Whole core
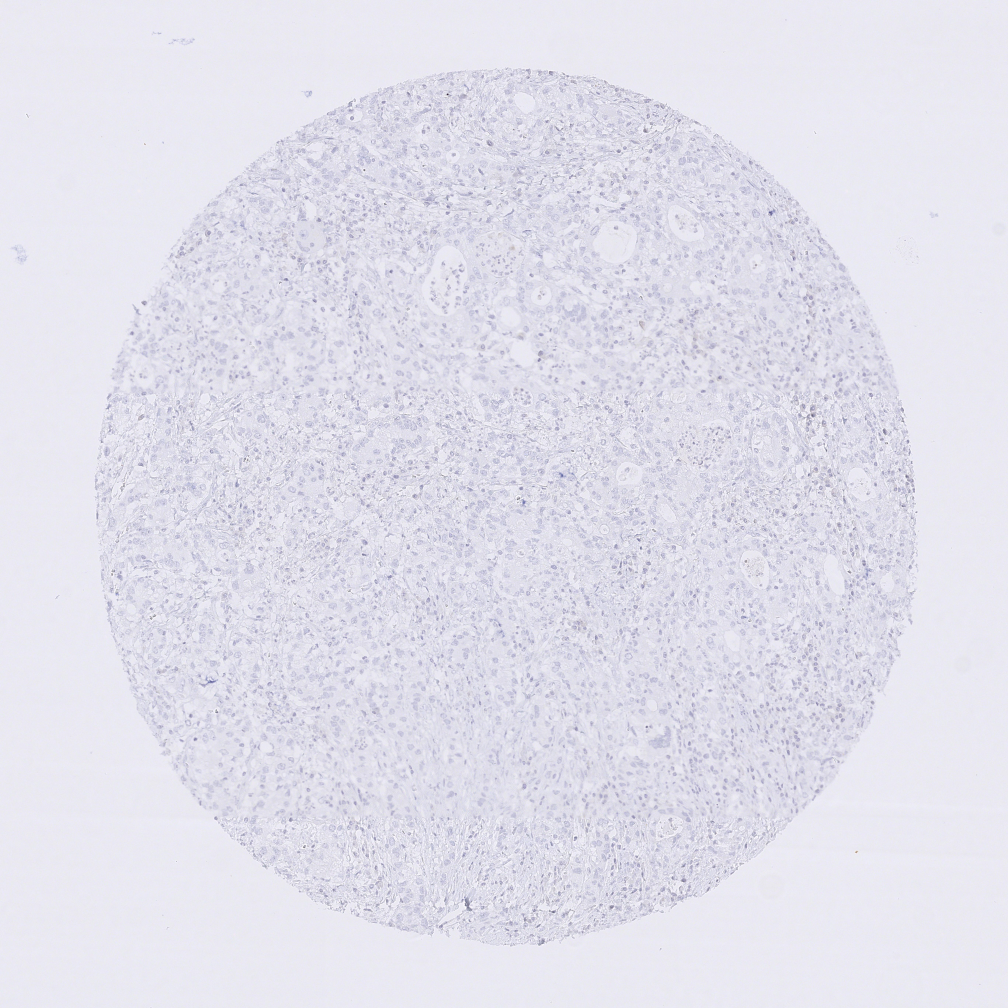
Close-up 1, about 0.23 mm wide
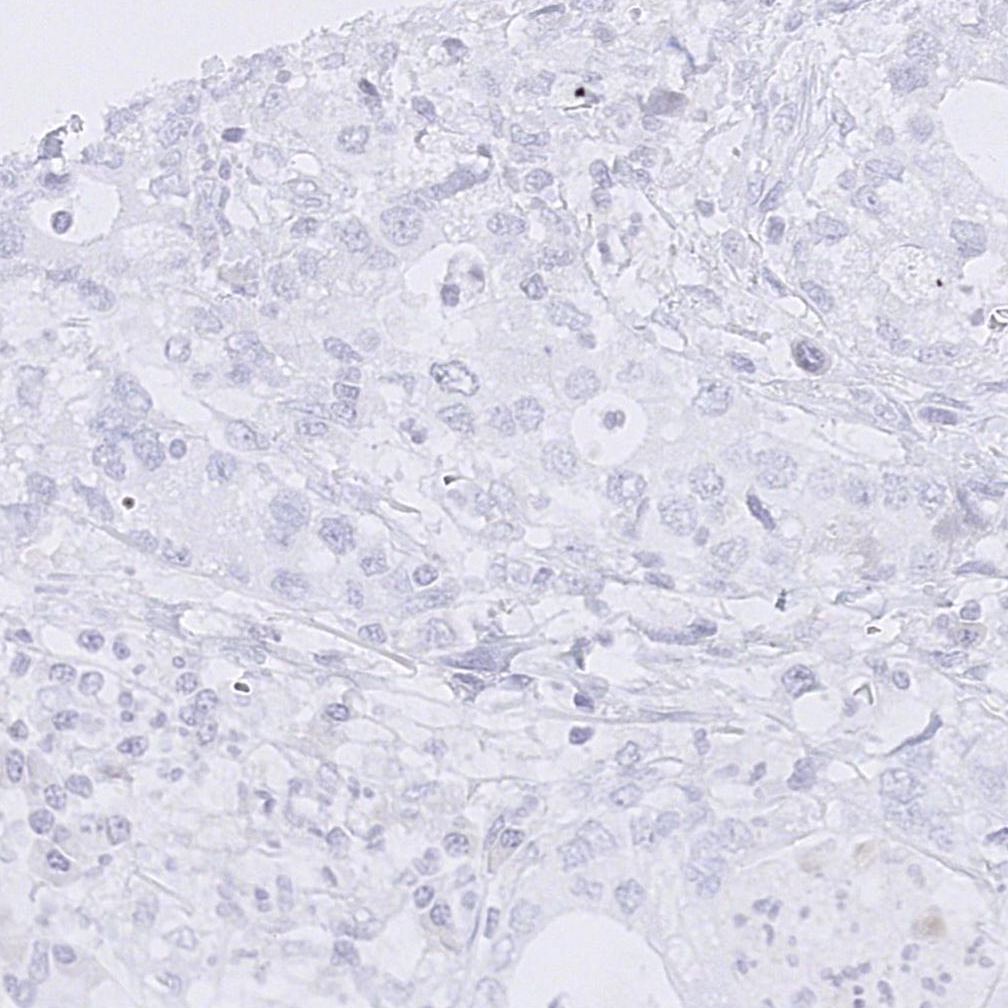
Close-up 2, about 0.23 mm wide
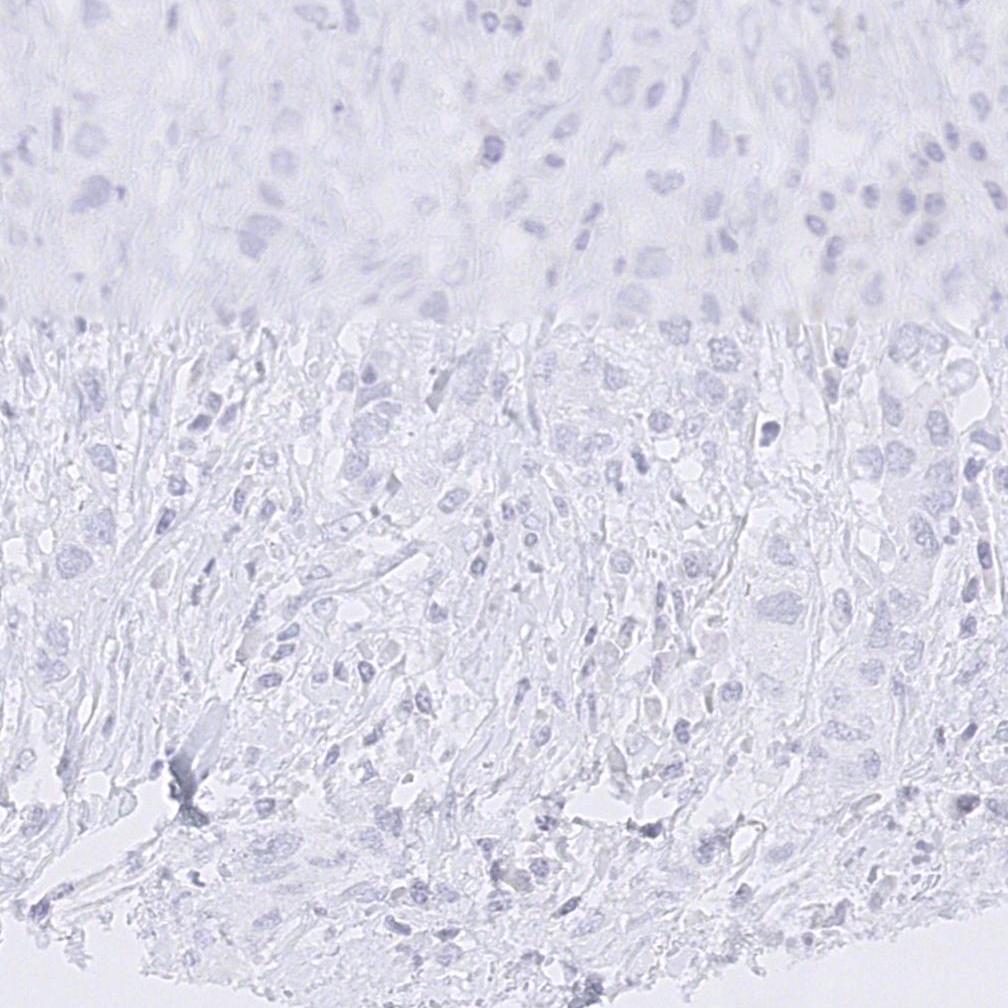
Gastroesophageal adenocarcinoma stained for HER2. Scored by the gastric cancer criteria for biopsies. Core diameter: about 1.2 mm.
HER2 score: 0, negative. This score means no membrane staining, or staining in fewer than 5 tumor cells.